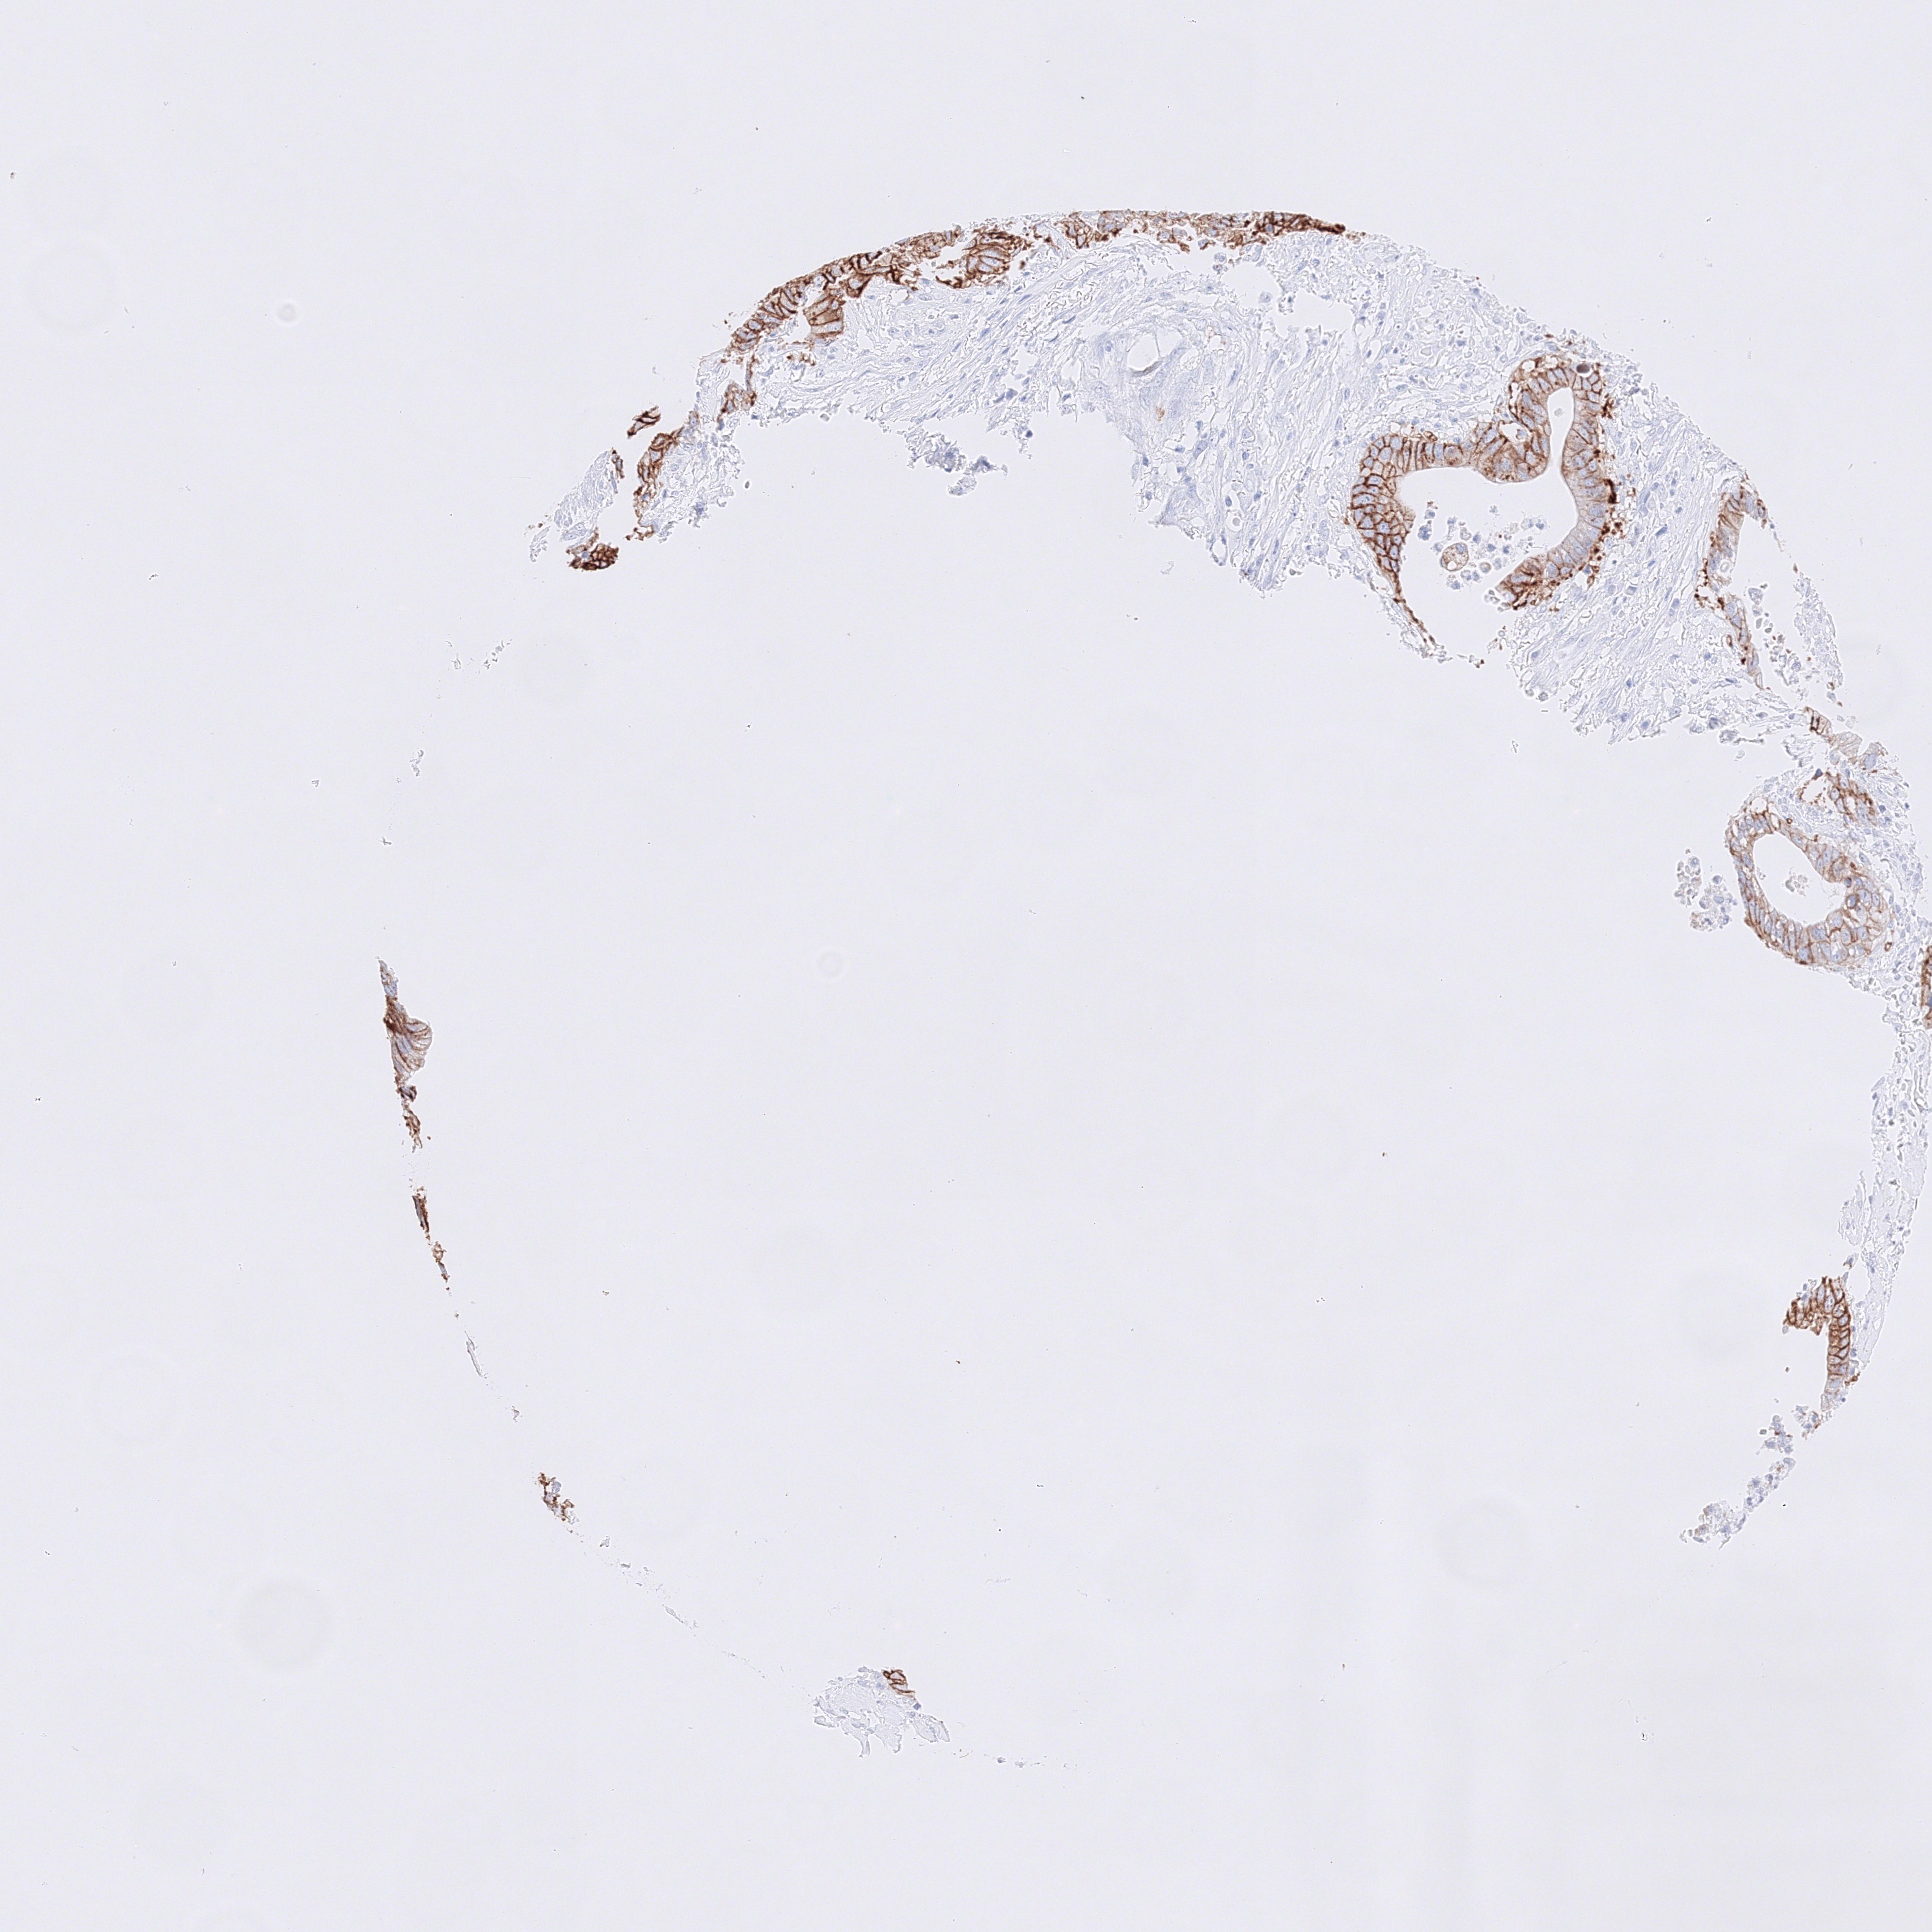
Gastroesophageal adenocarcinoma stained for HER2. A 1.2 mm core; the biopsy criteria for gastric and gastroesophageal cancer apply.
HER2 IHC score: 3+, positive. This score means a cluster of 5 or more tumor cells with strong membrane staining, complete, basolateral or lateral.